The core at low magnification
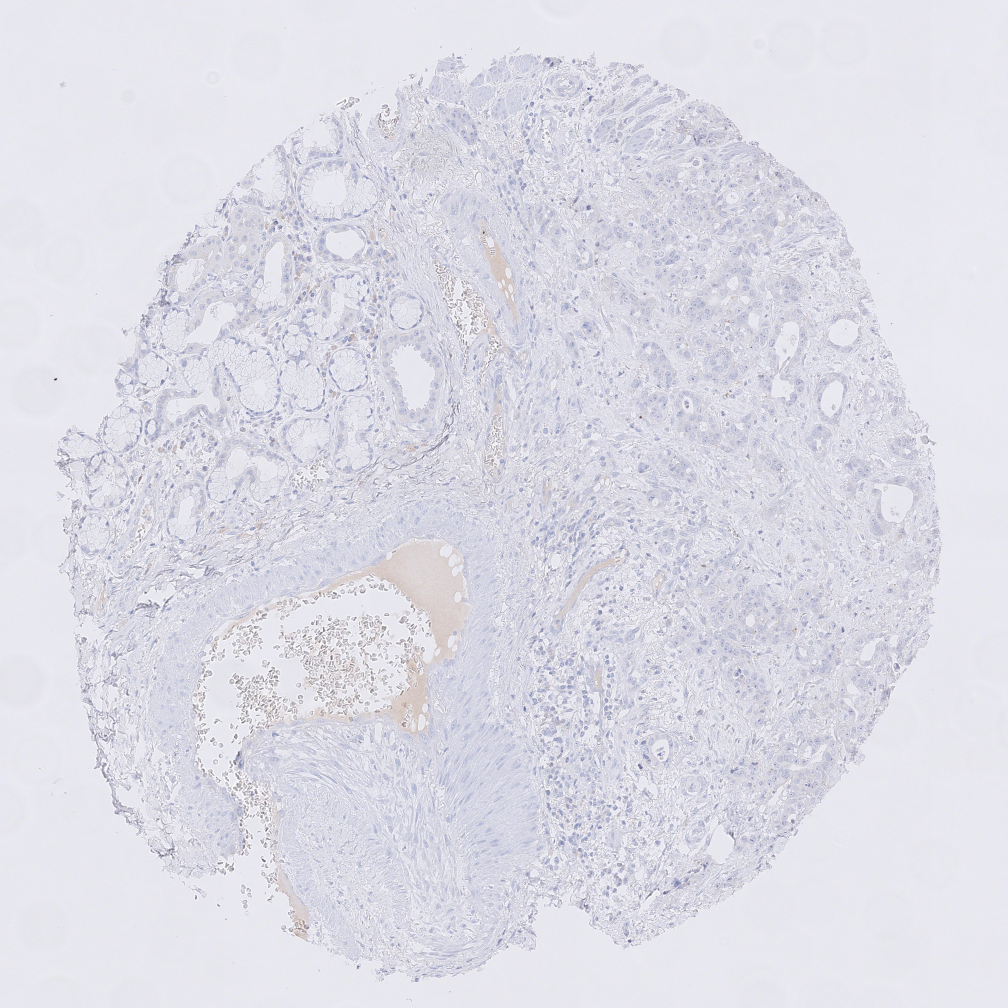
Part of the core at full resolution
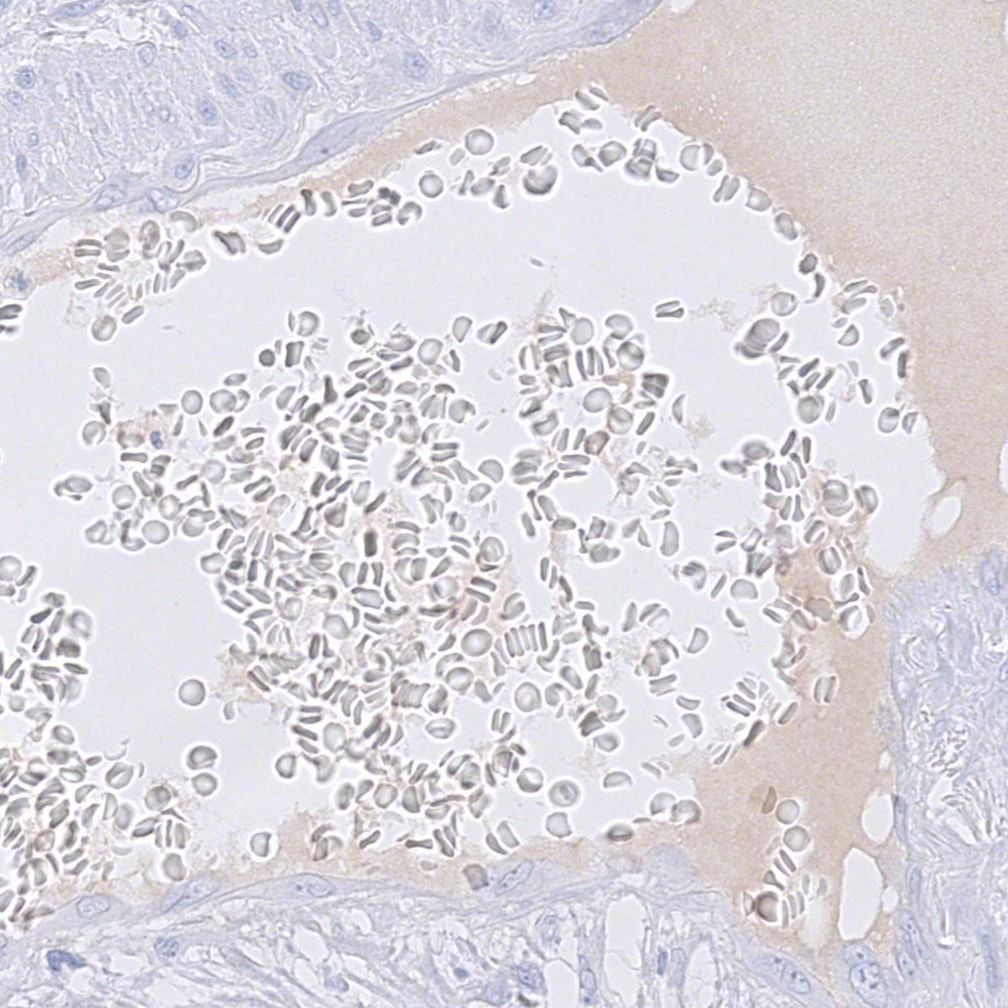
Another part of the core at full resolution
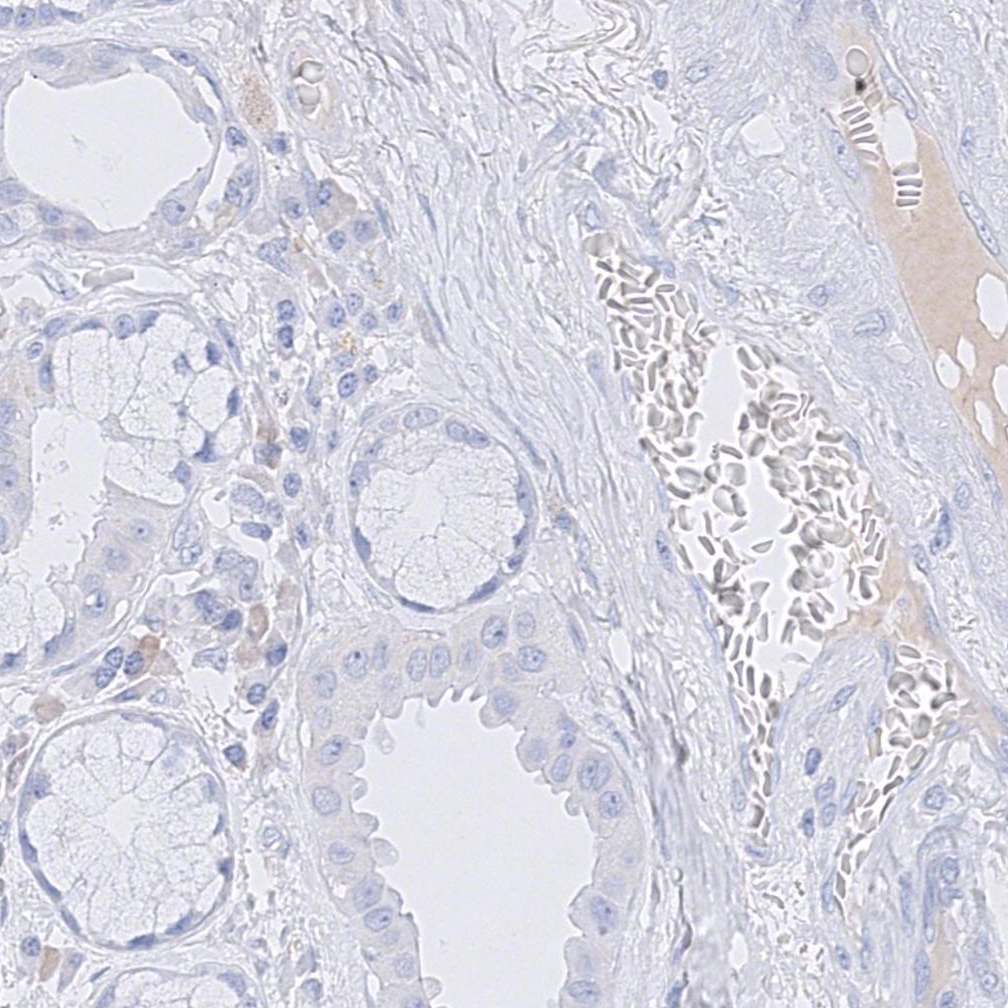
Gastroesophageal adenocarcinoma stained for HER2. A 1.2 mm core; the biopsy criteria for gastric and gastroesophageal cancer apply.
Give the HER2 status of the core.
This core's HER2 status is negative.